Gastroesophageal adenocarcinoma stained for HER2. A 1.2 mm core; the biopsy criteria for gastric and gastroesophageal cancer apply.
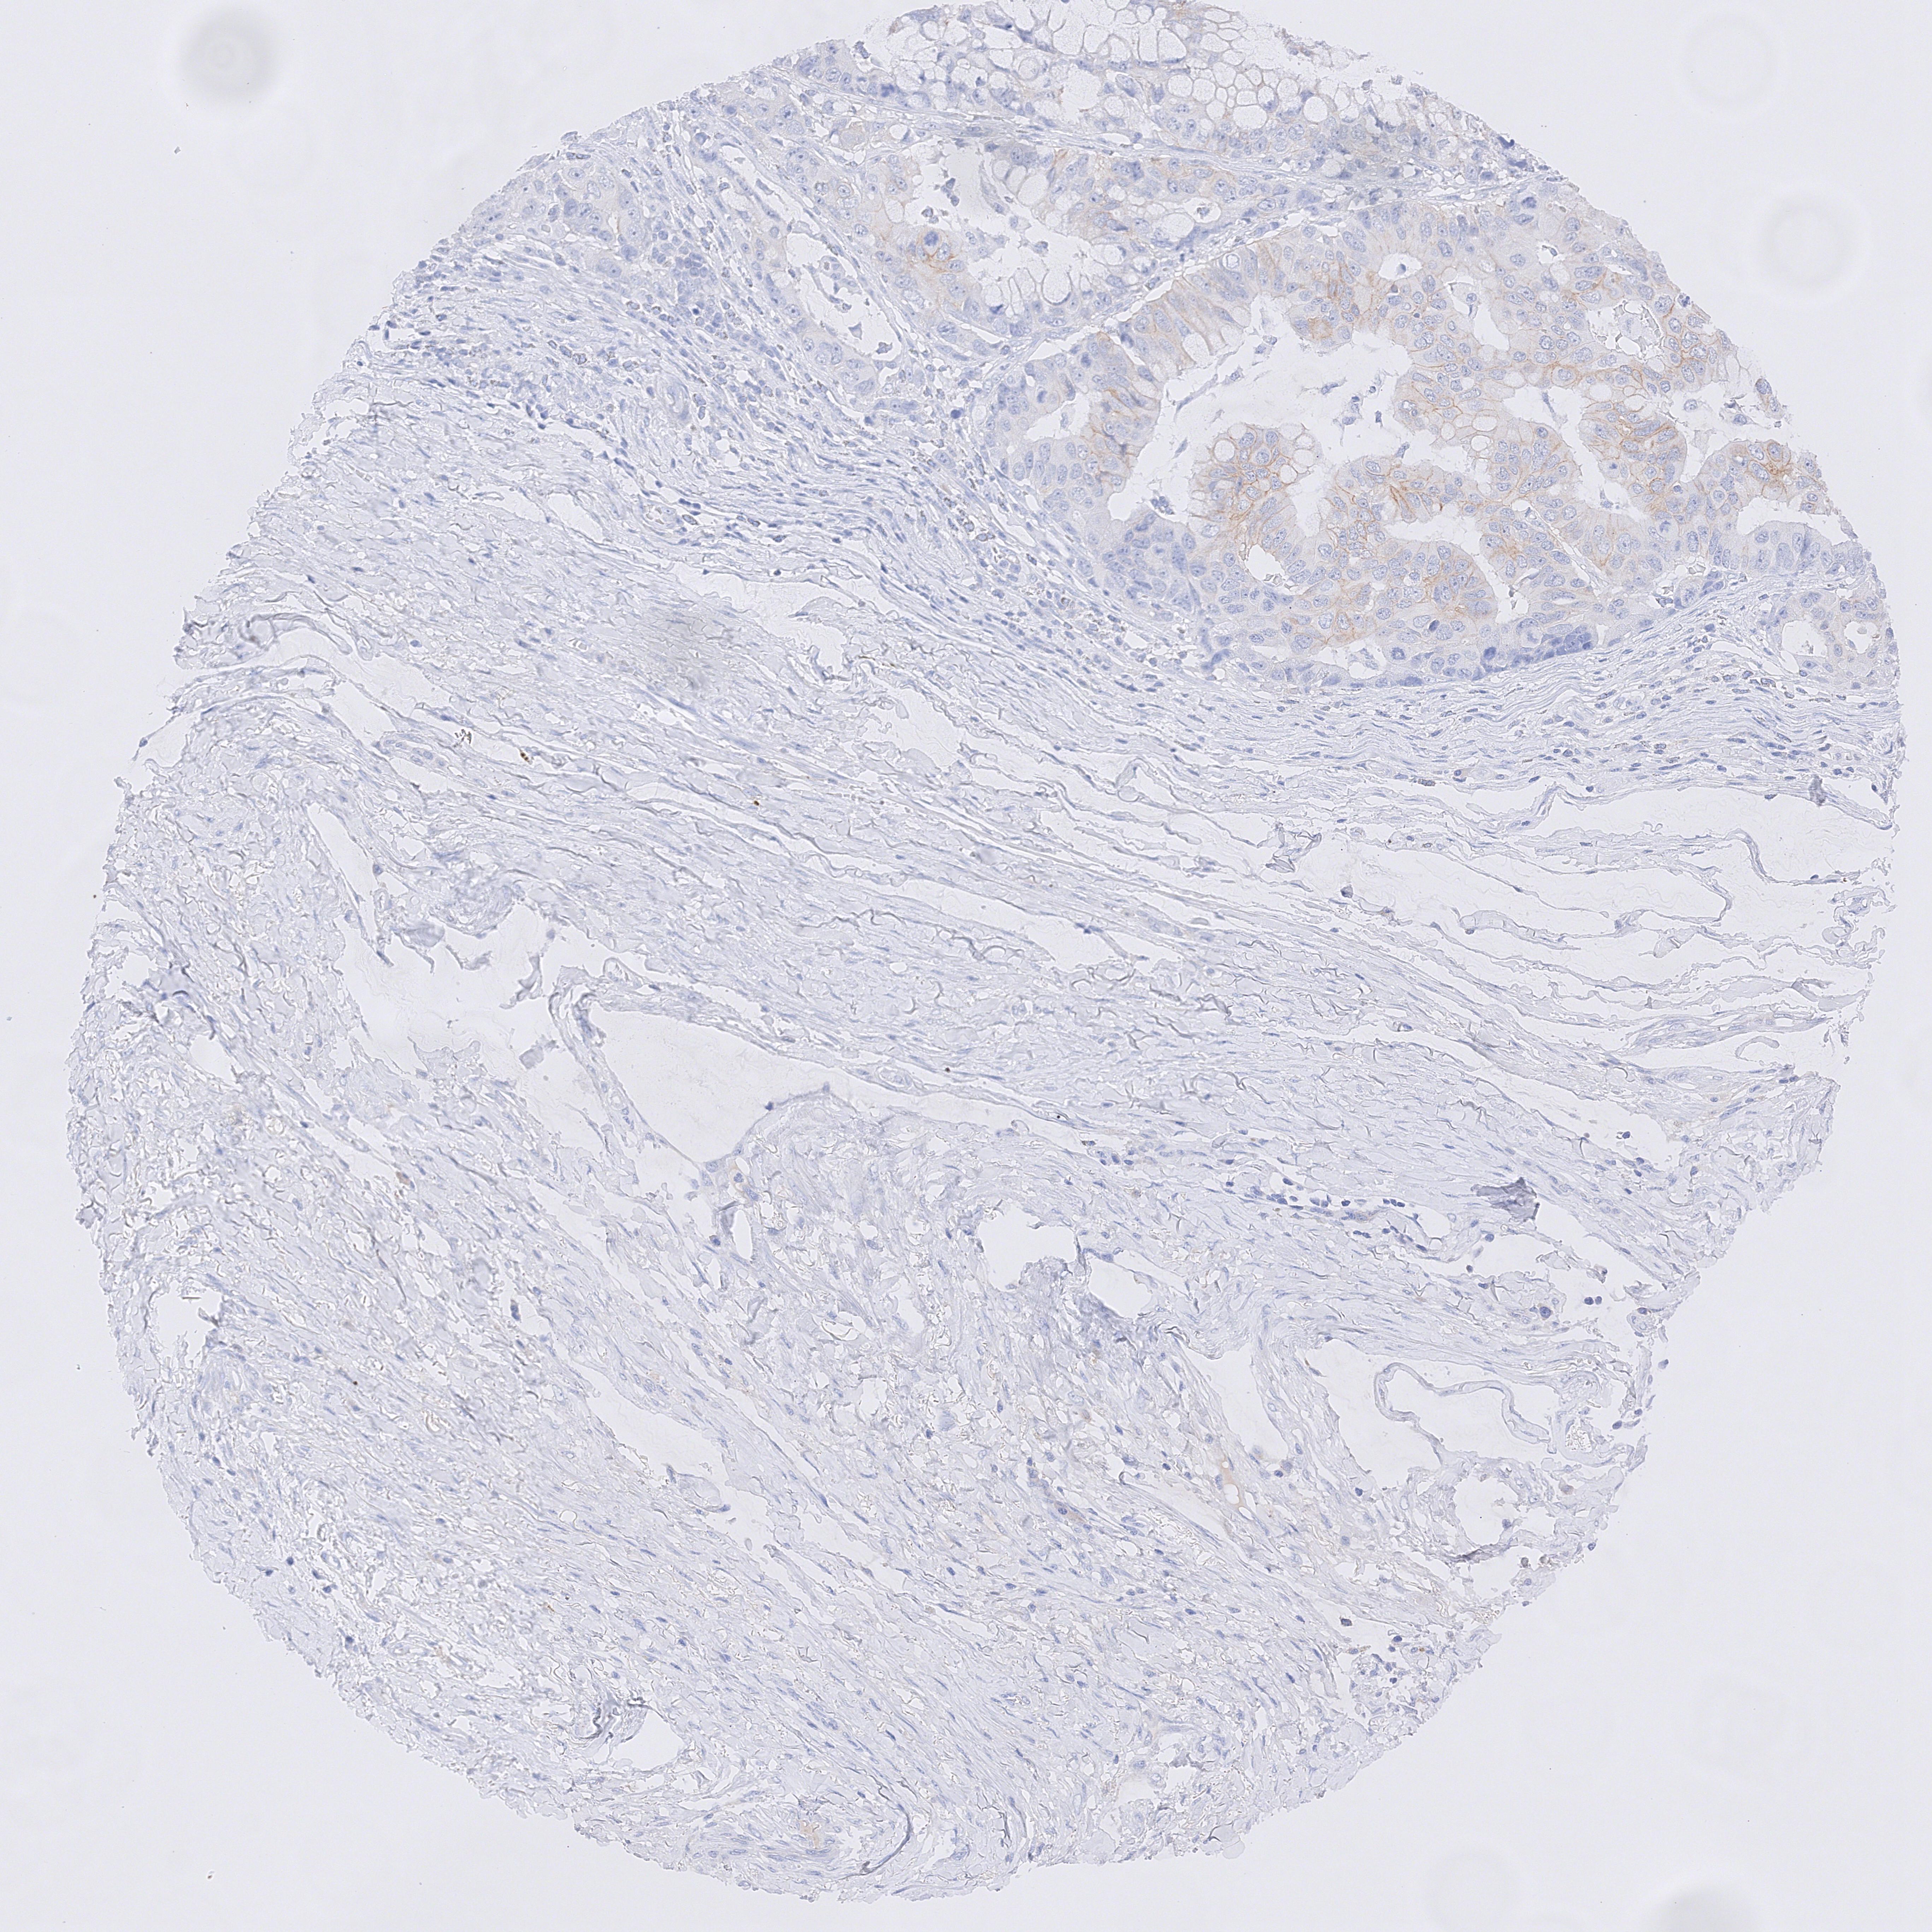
This core's HER2 status is negative.